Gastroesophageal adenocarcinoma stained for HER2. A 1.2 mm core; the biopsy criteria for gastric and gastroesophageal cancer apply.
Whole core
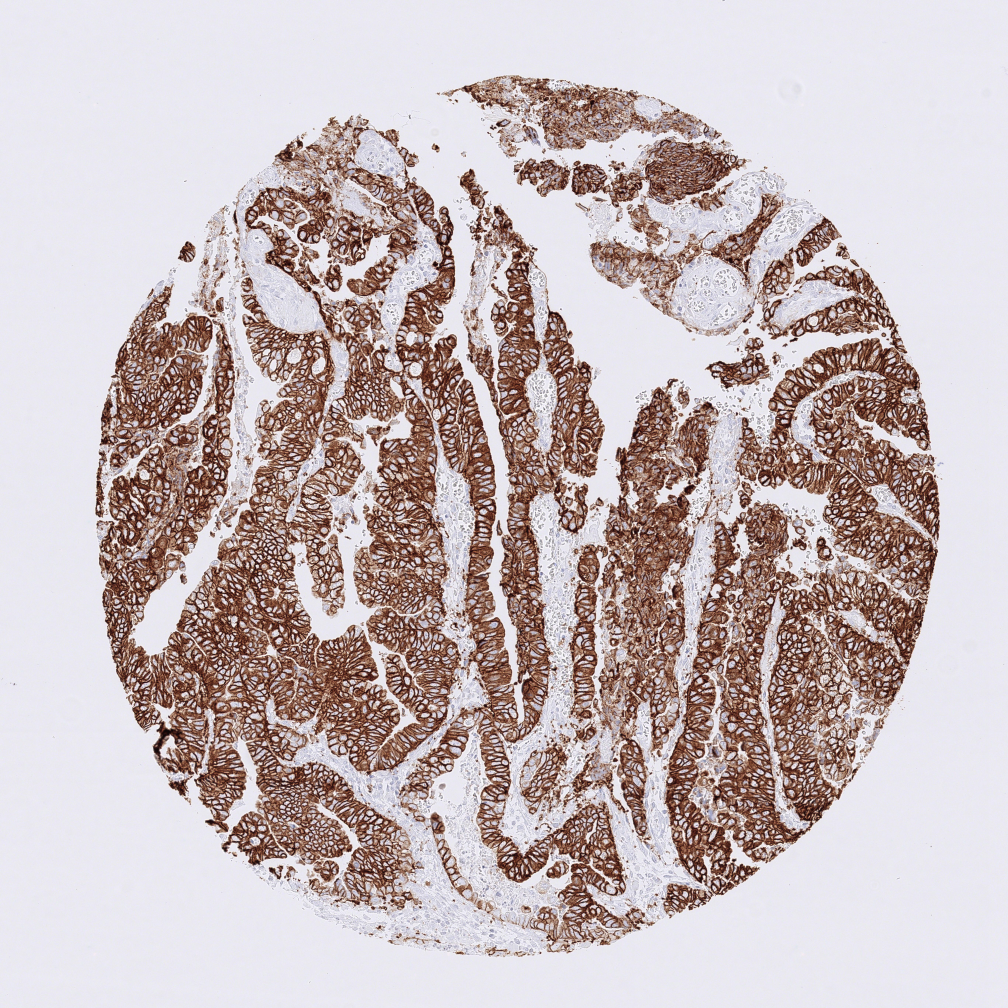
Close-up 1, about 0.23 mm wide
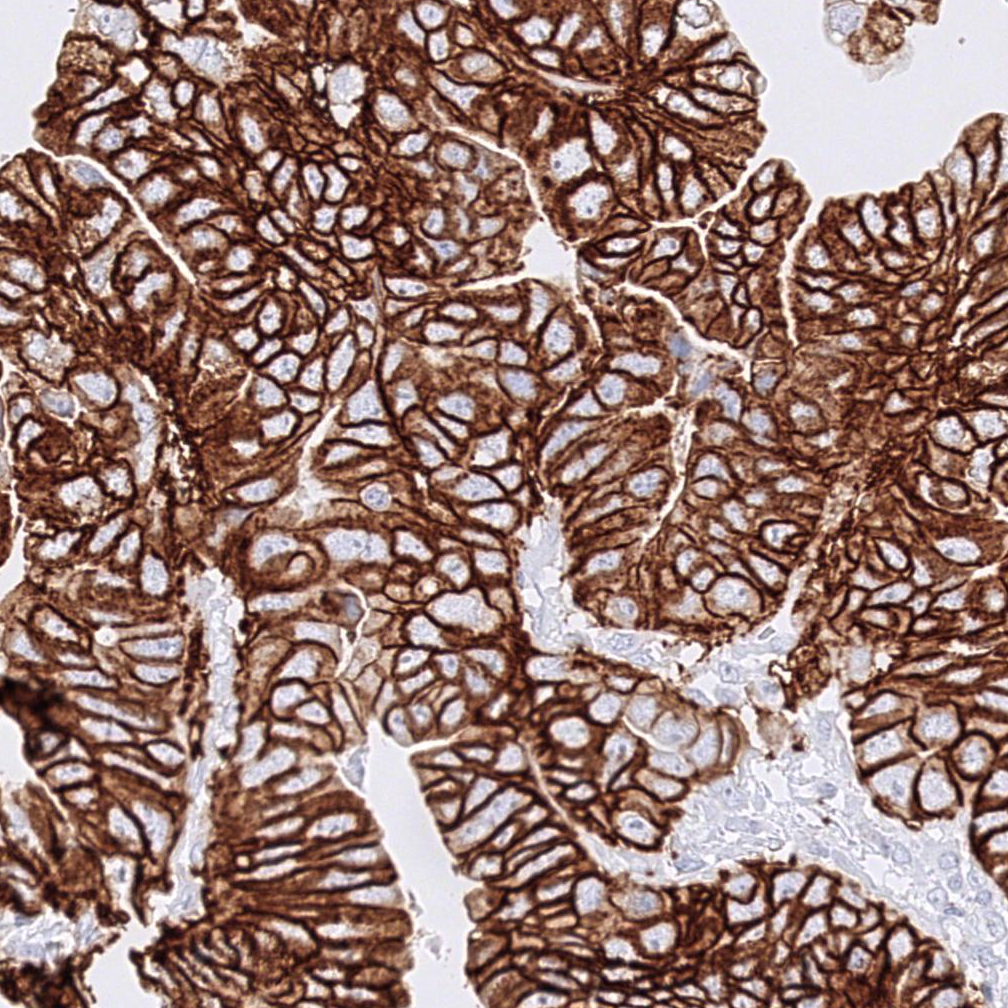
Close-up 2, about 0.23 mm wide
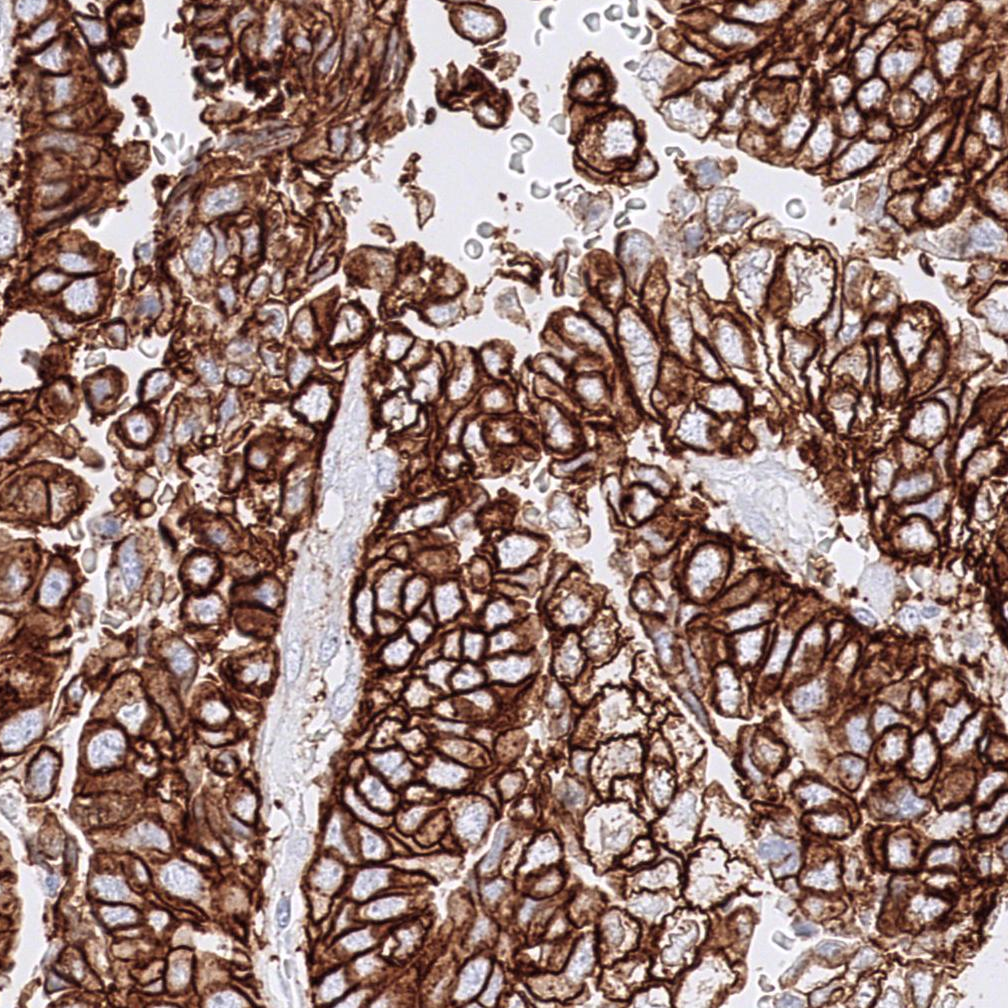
HER2 score: 3+
Interpretation: positive